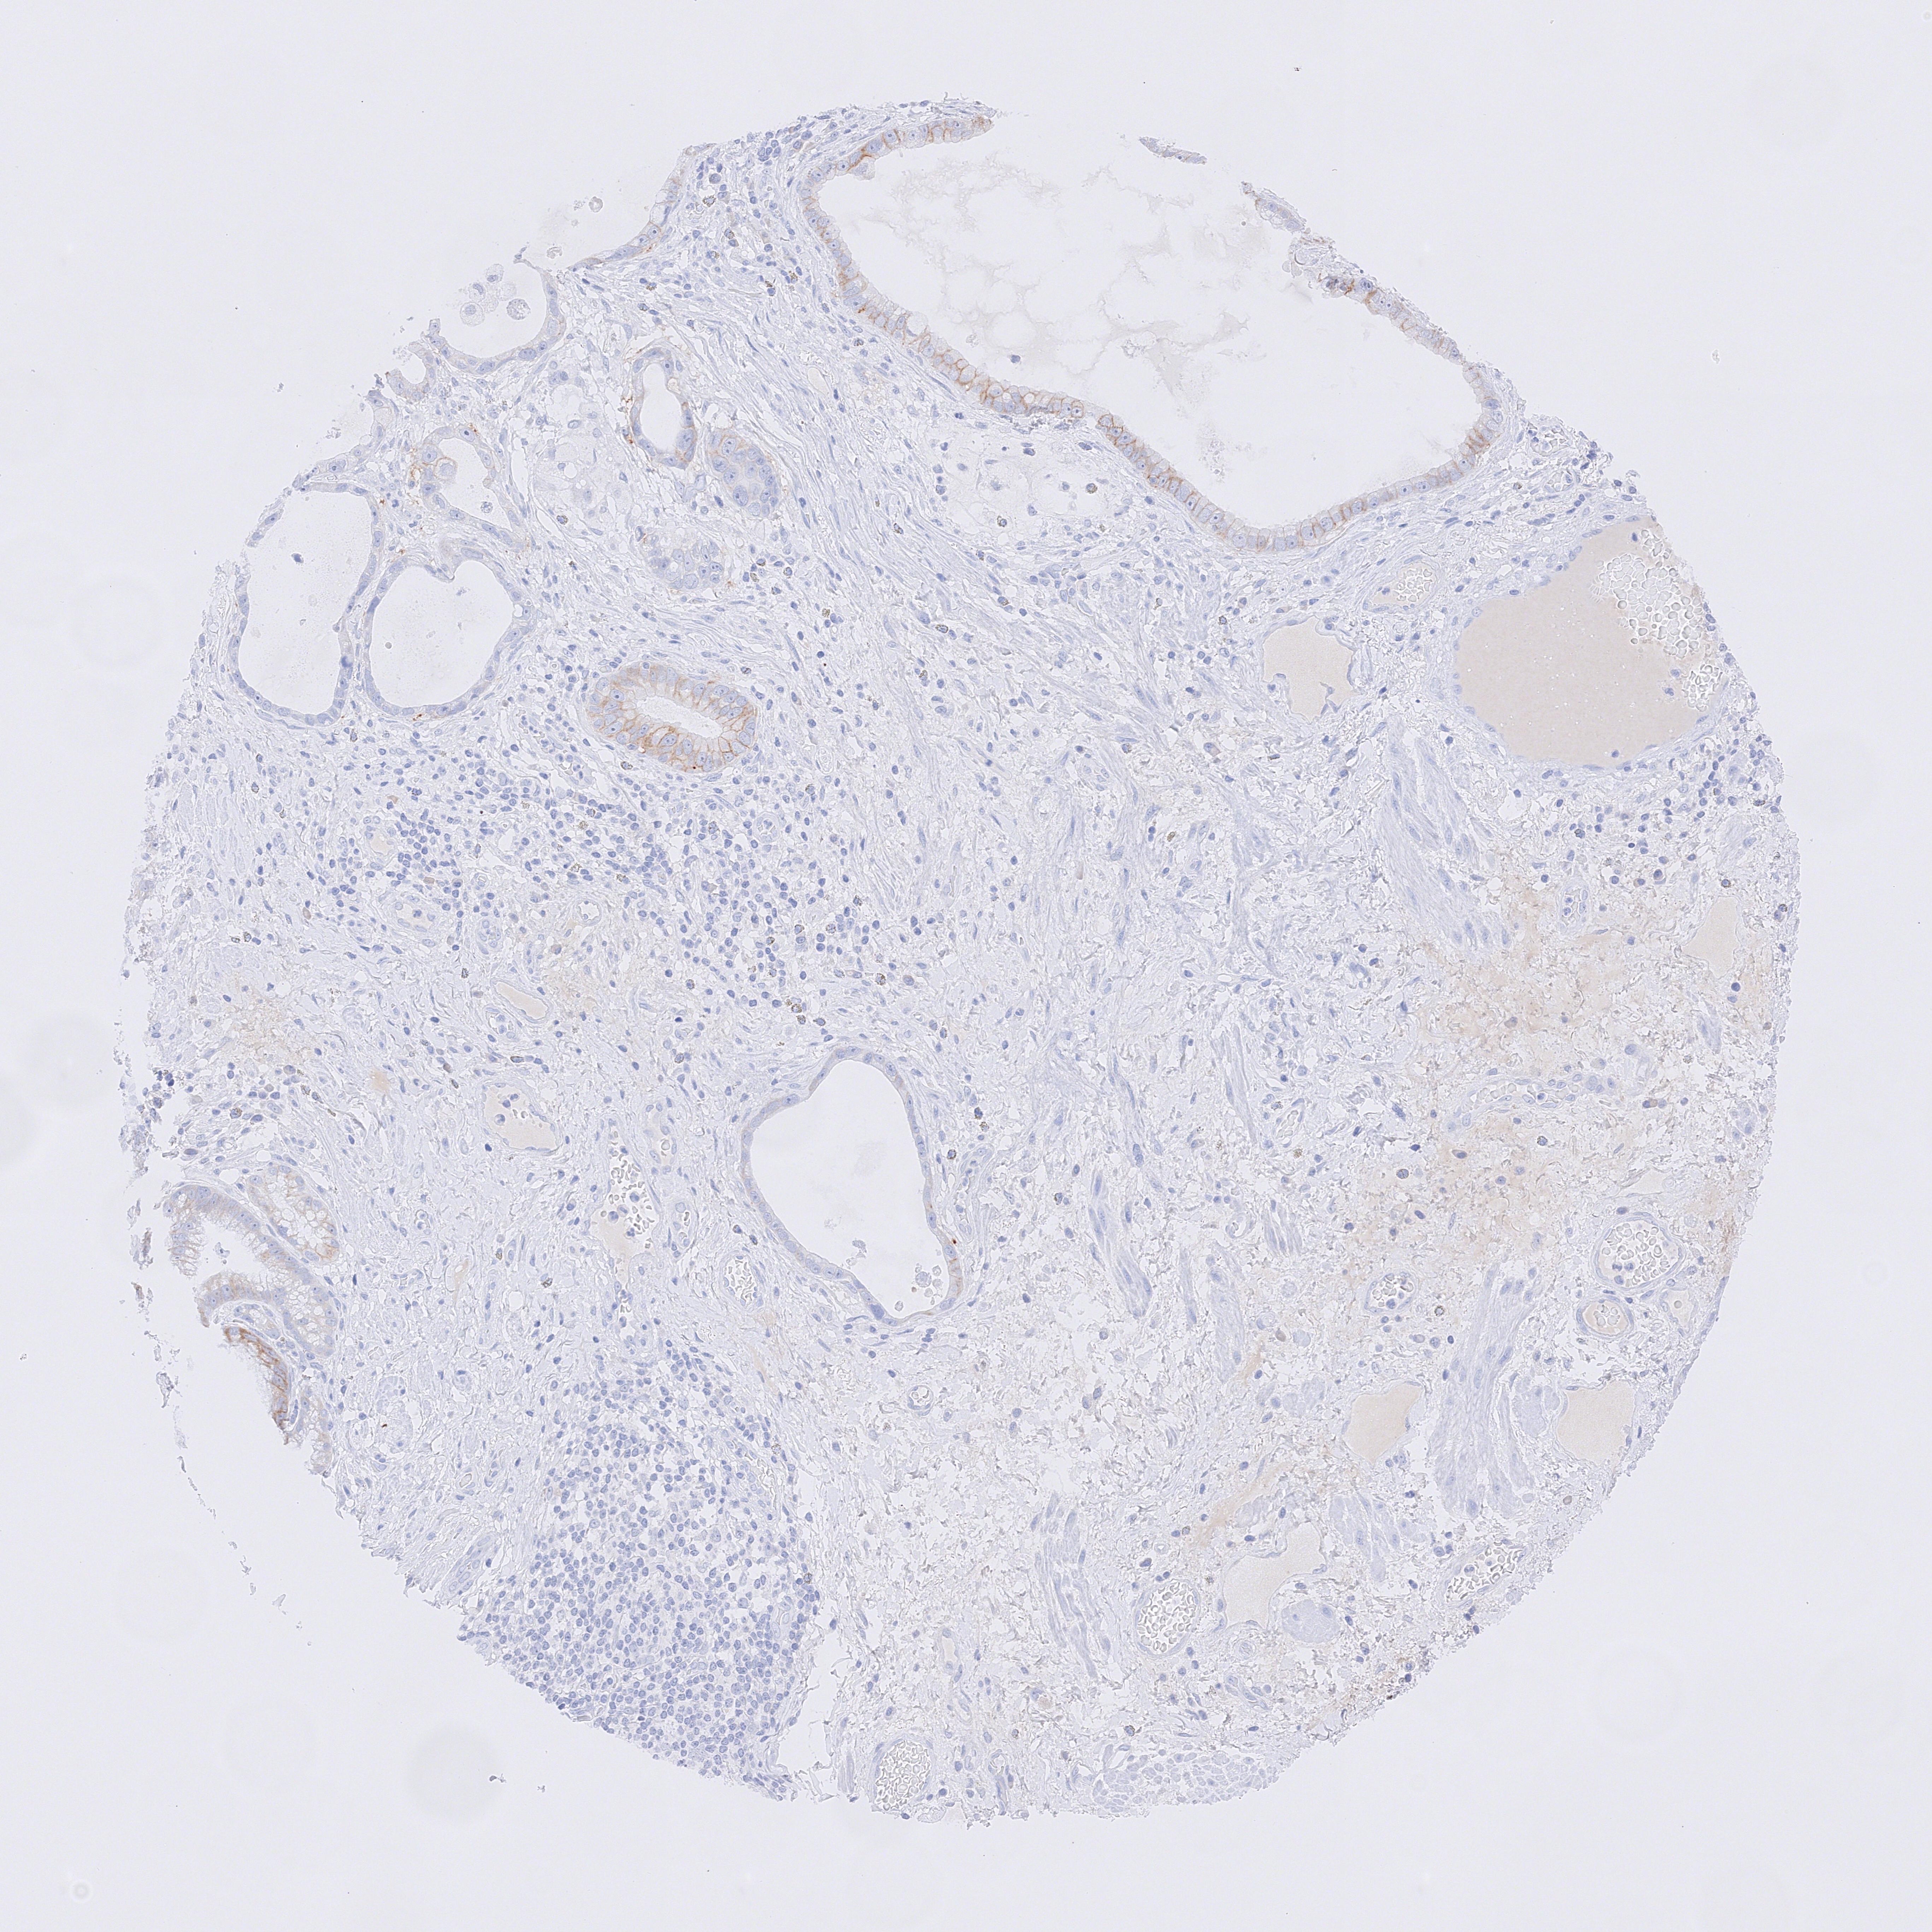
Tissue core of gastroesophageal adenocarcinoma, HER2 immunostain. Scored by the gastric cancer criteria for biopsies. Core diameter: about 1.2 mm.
{"her2_status": "negative"}